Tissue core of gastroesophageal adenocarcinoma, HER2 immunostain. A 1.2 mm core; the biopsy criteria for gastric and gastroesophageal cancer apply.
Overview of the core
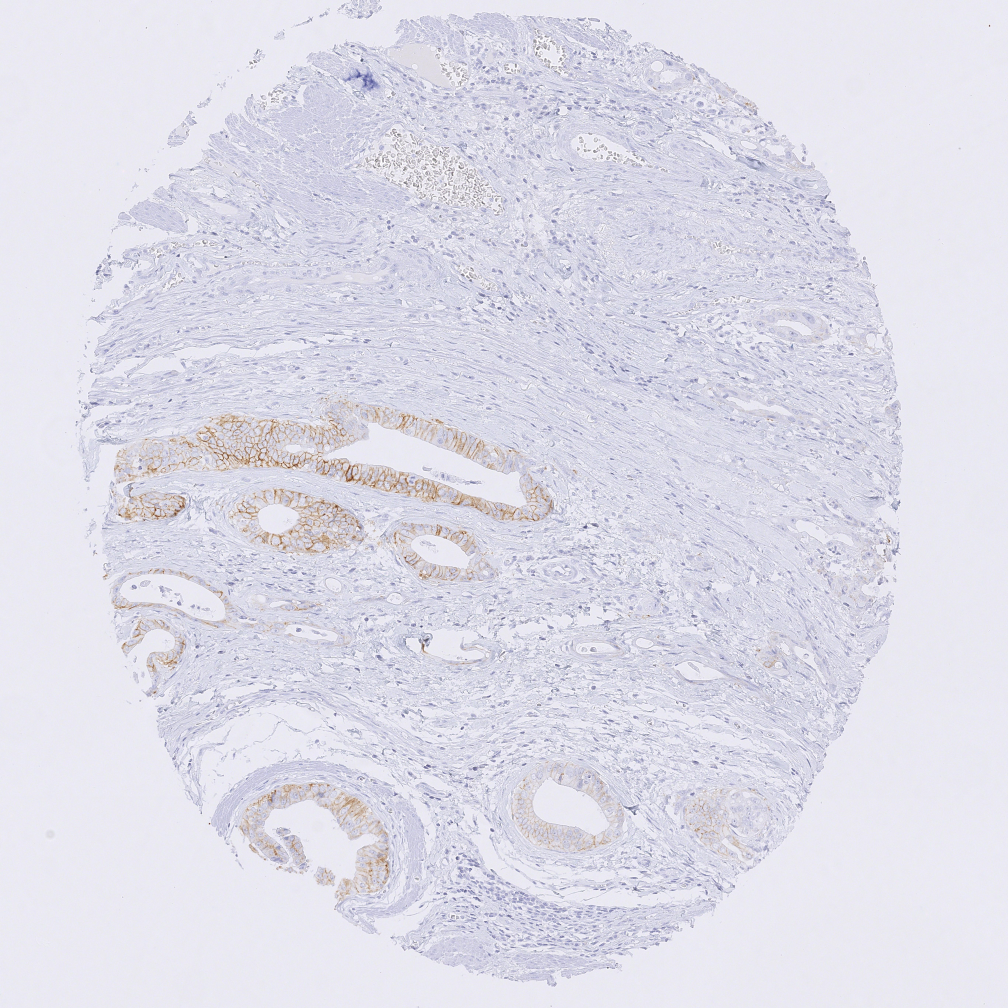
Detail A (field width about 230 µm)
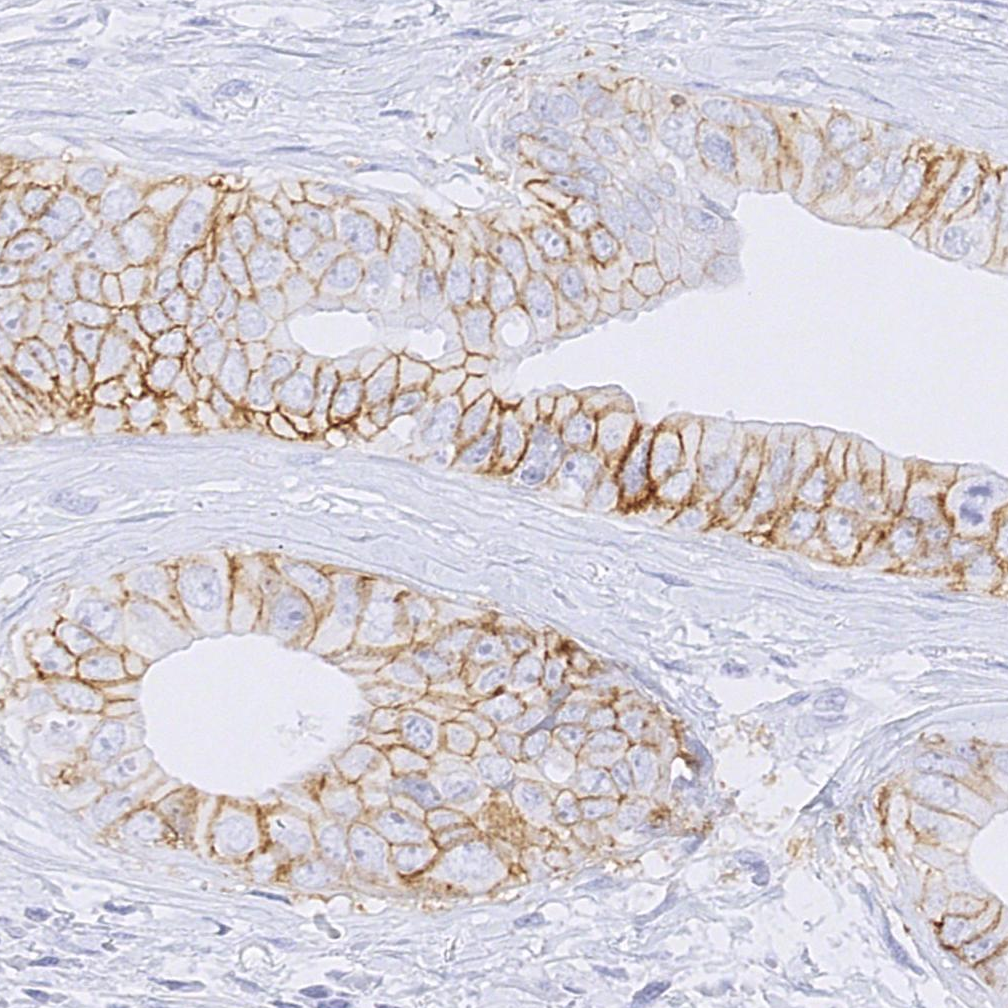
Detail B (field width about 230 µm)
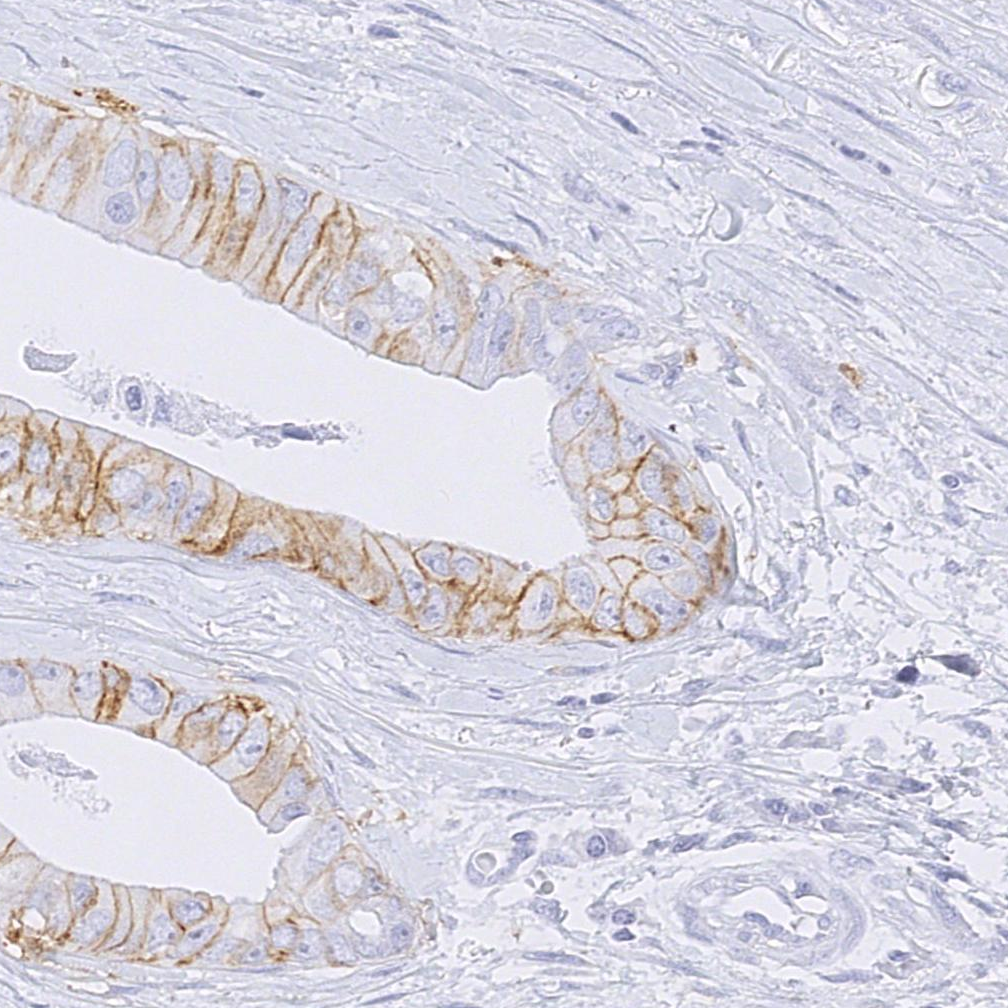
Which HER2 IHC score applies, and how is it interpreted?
HER2 score 2+, defined as weak to moderate complete, basolateral or lateral membrane staining in a group of at least 5 tumor cells. The result is equivocal.
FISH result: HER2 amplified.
Final HER2 status: positive.